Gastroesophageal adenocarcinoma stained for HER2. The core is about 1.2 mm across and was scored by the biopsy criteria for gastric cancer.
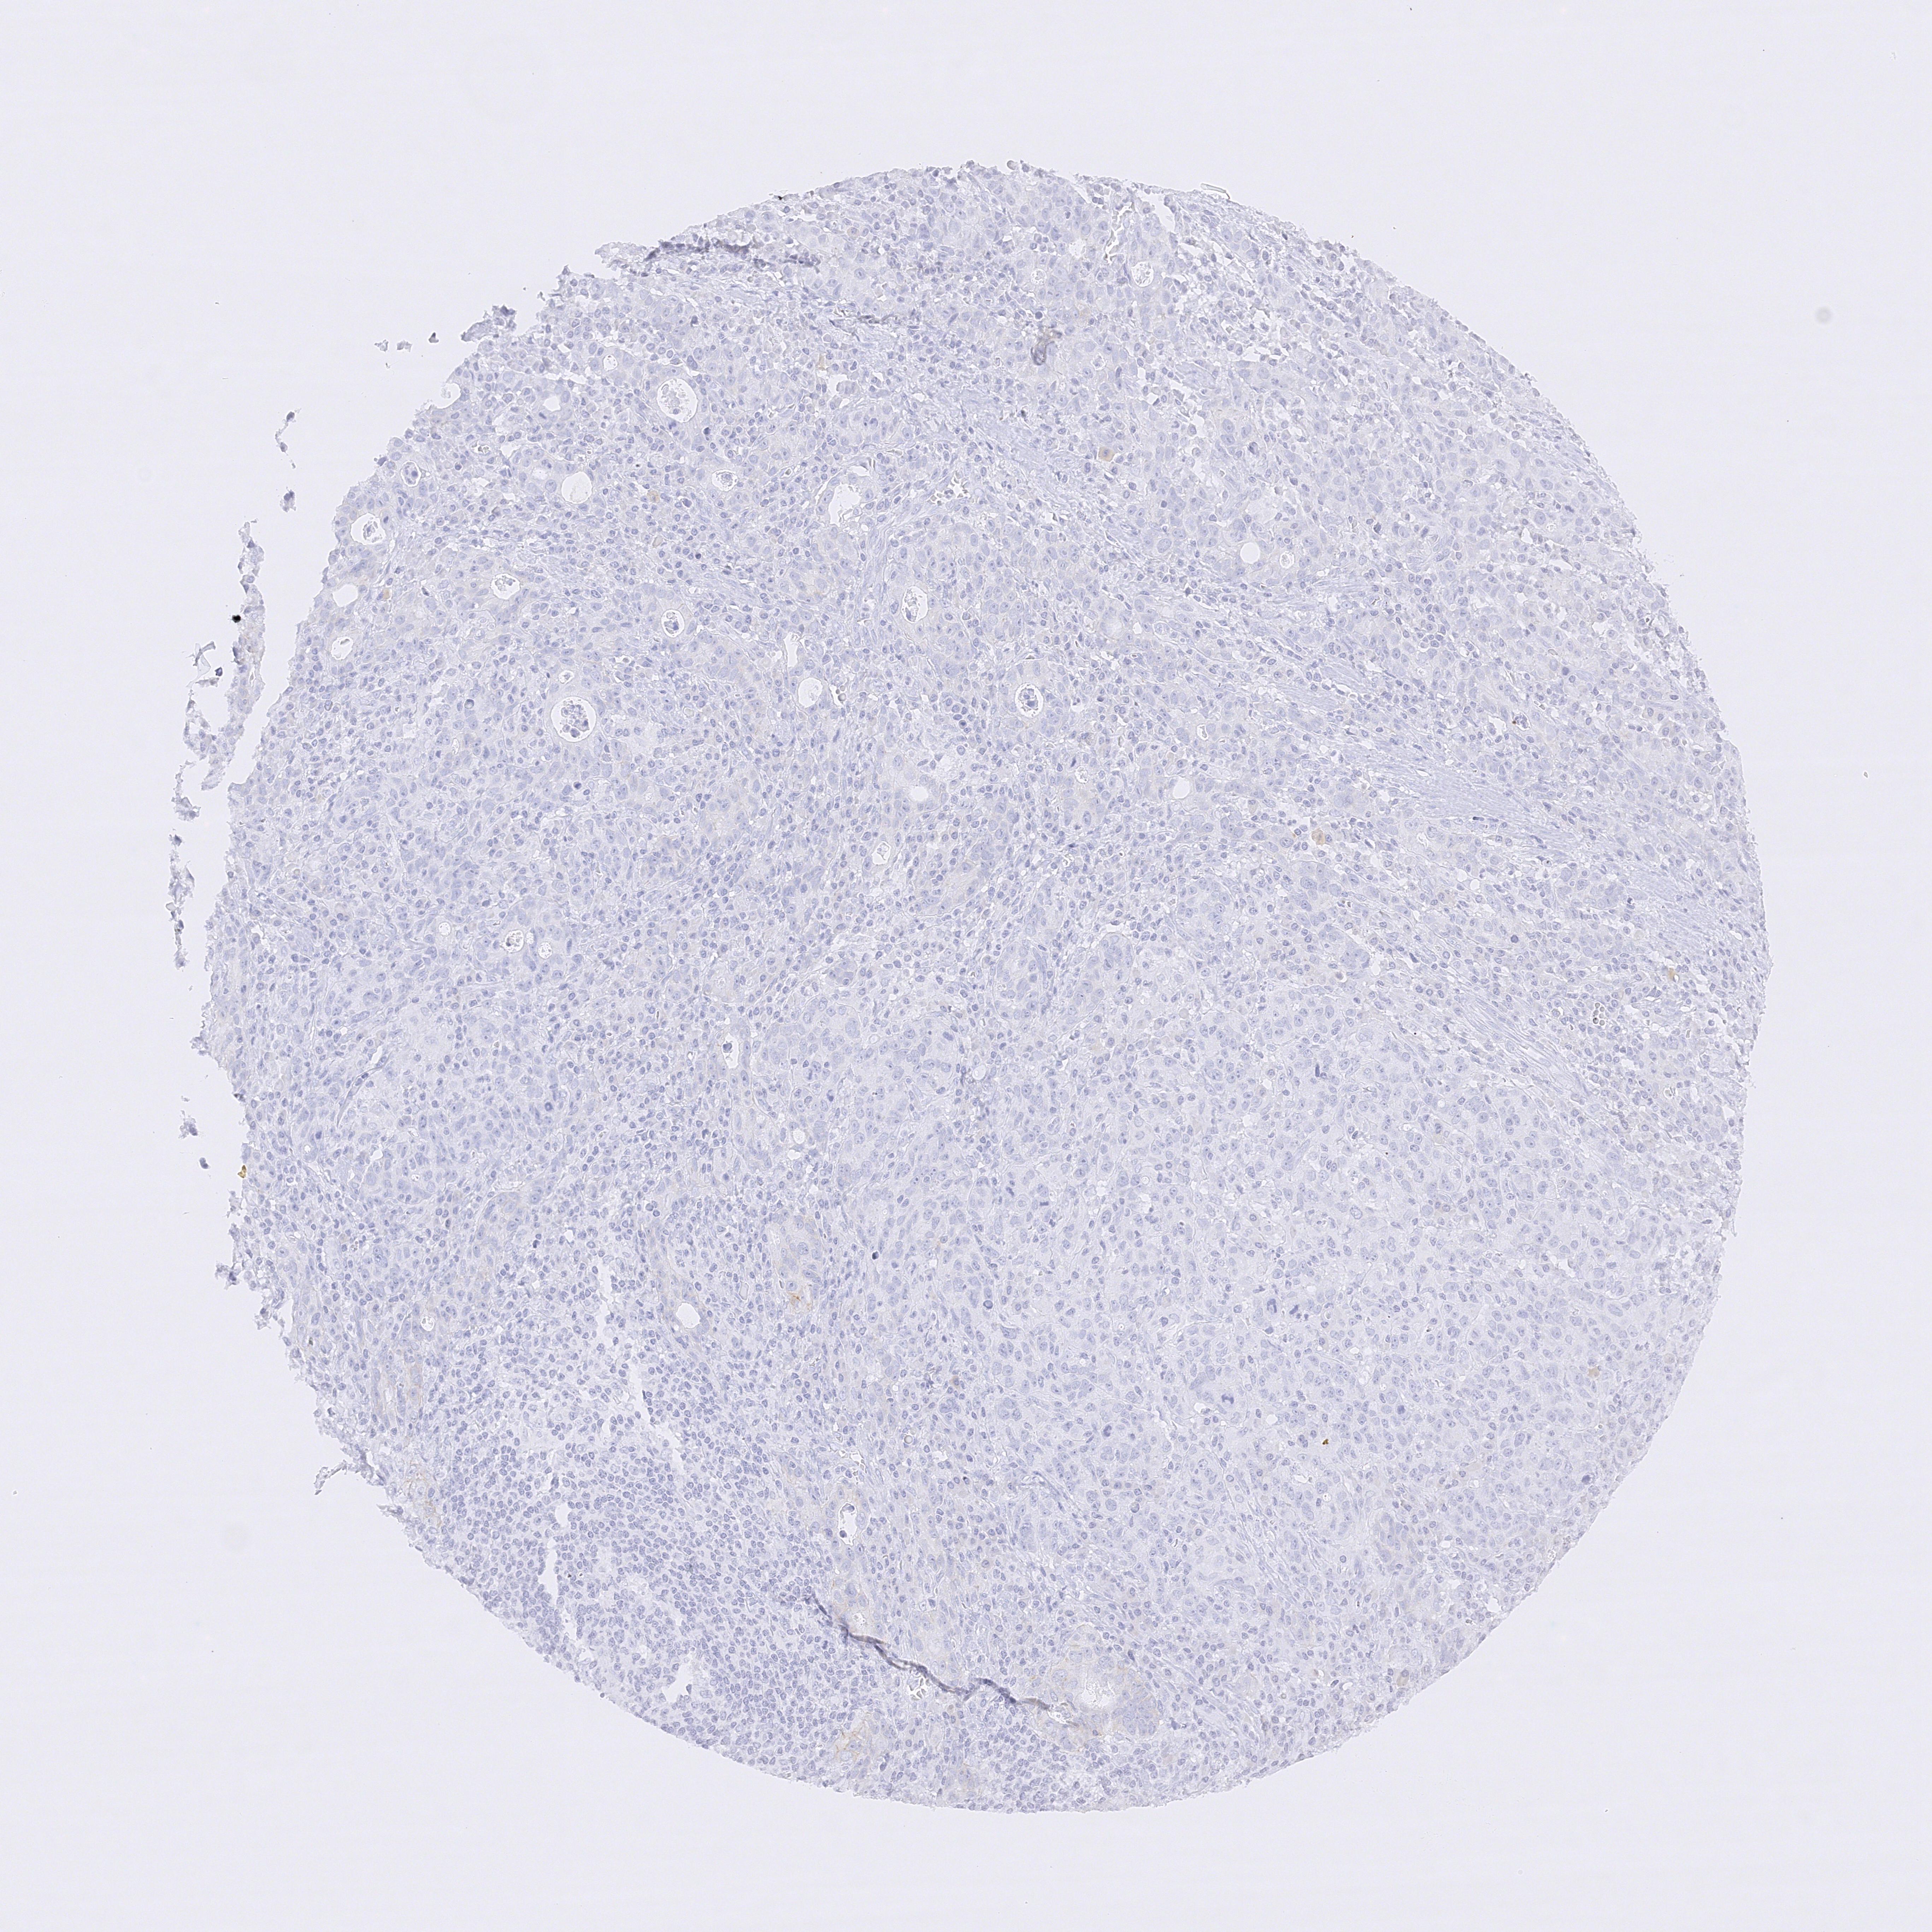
IHC score: 0, negative. This score means no membrane staining, or staining in fewer than 5 tumor cells.